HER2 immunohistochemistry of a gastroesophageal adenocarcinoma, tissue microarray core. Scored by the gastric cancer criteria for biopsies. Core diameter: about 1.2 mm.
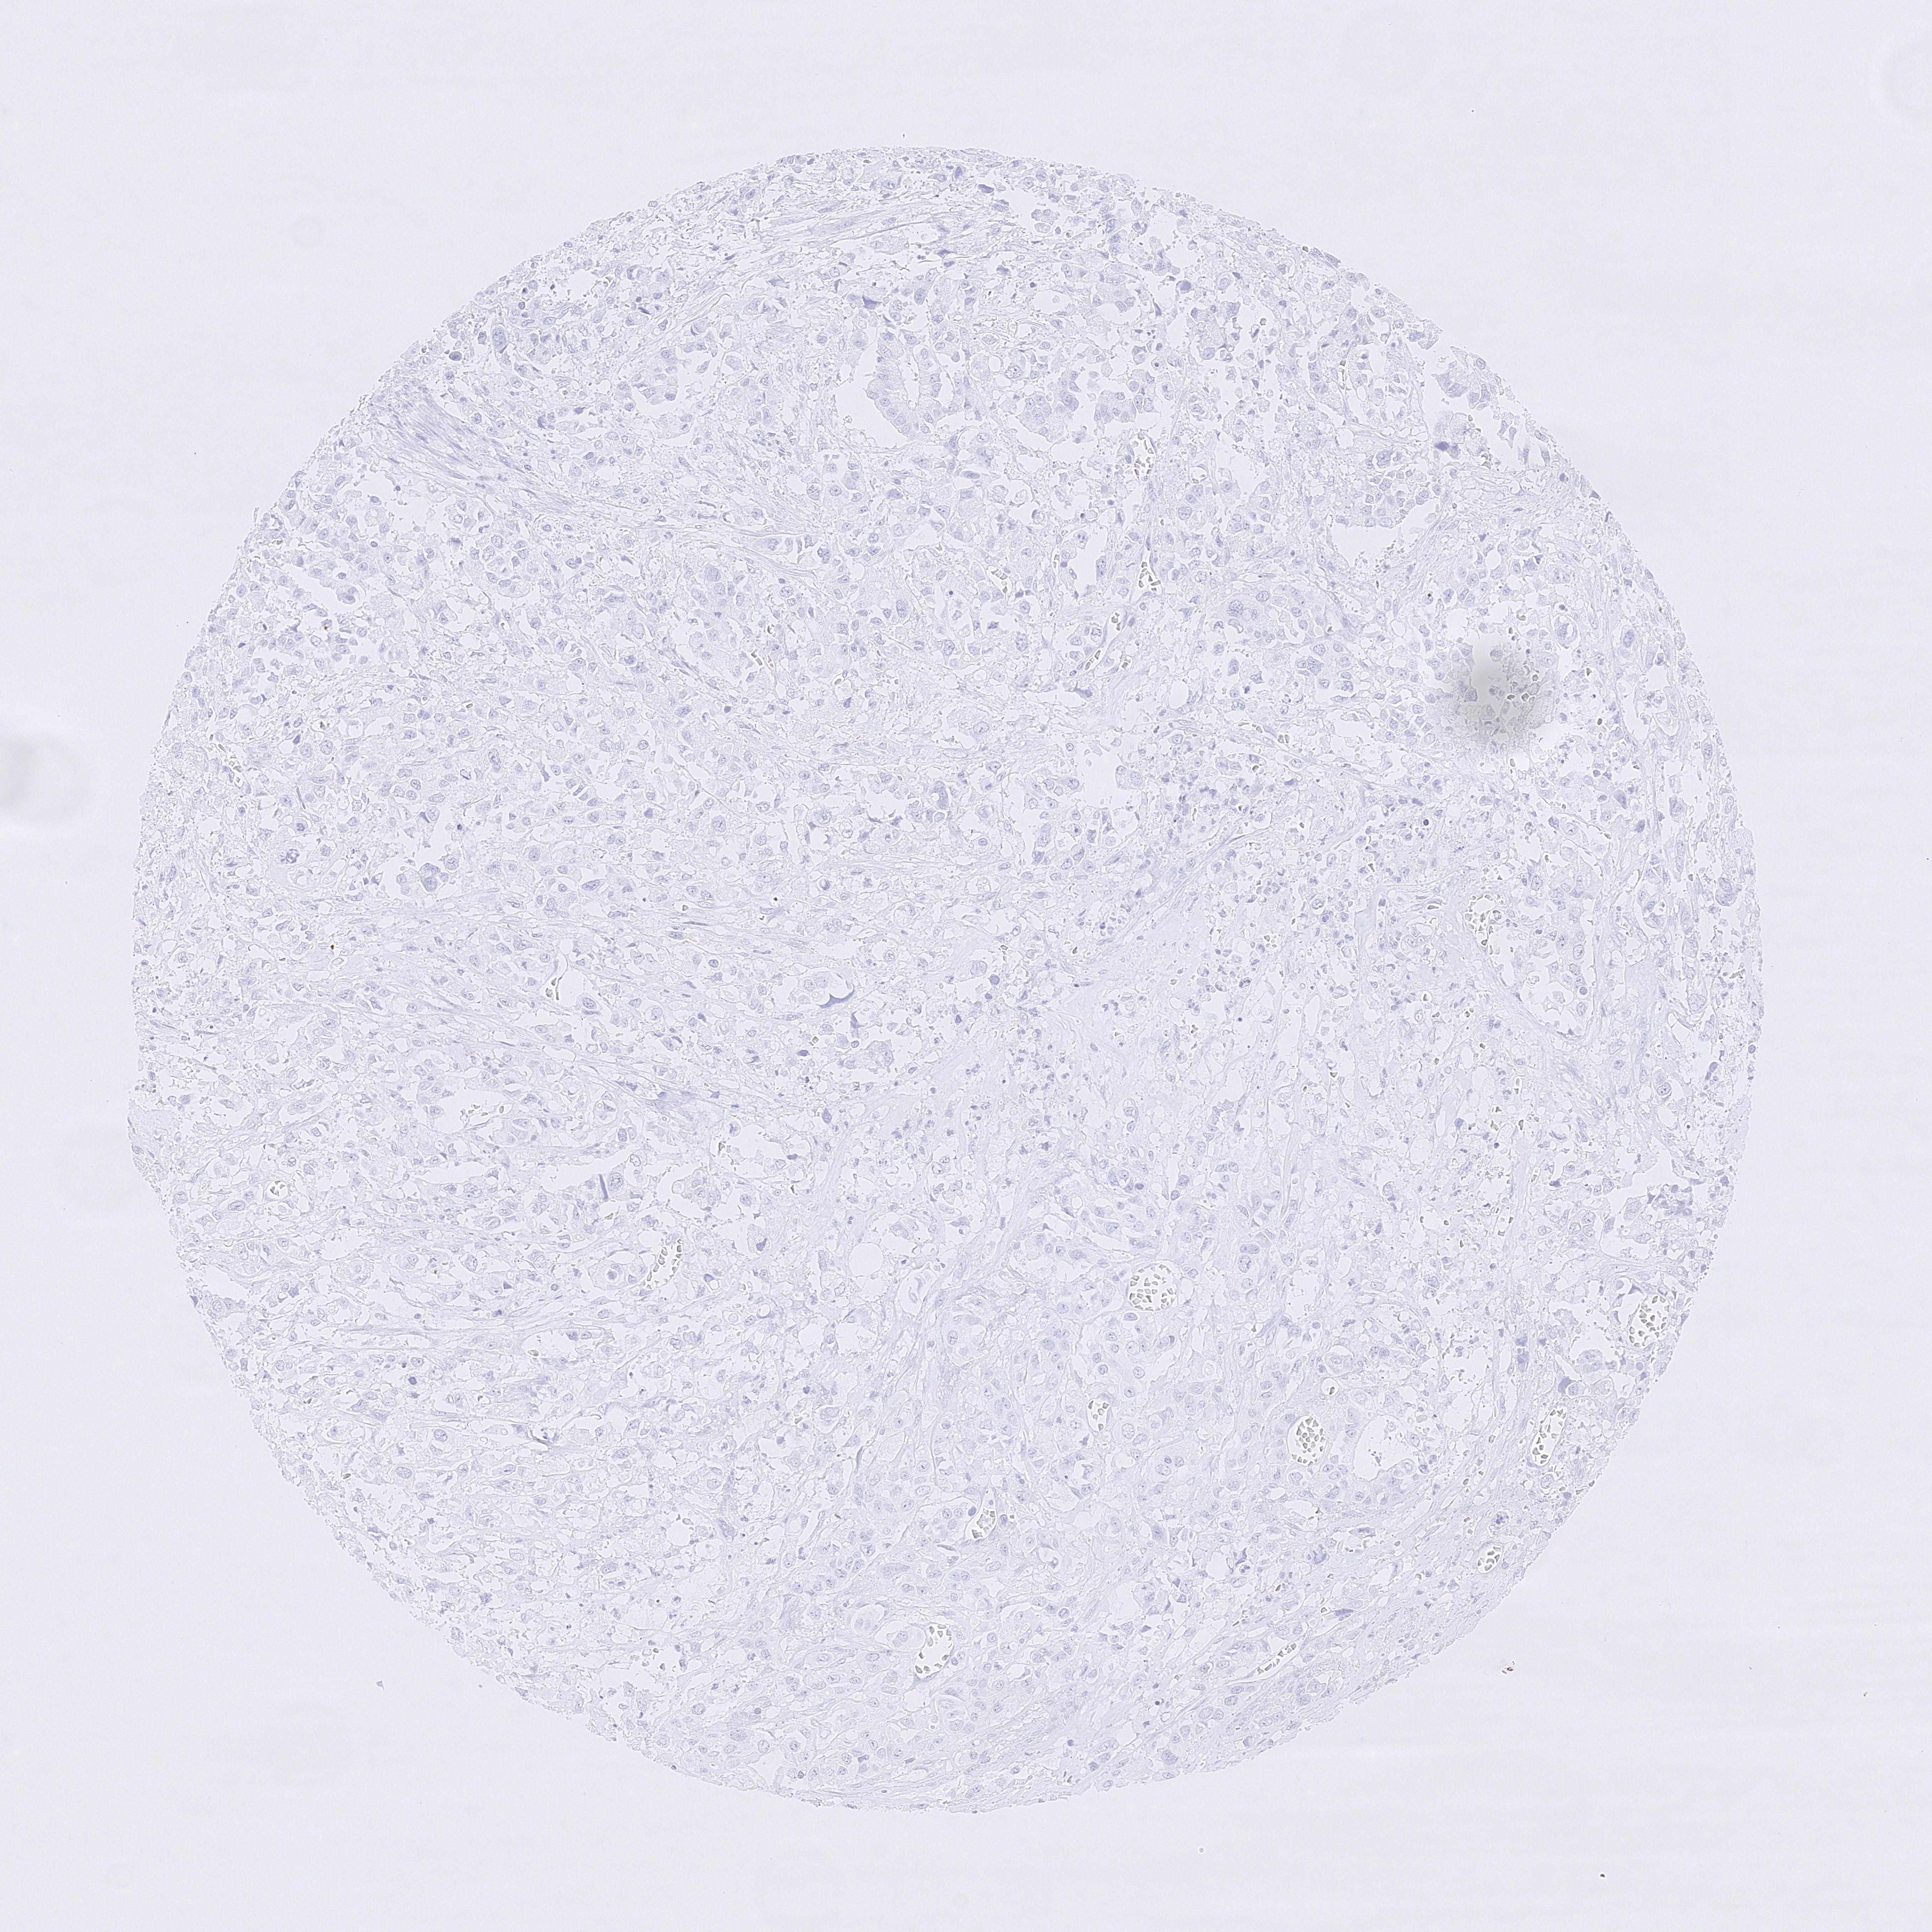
Negative for HER2 by immunohistochemistry (score 0).